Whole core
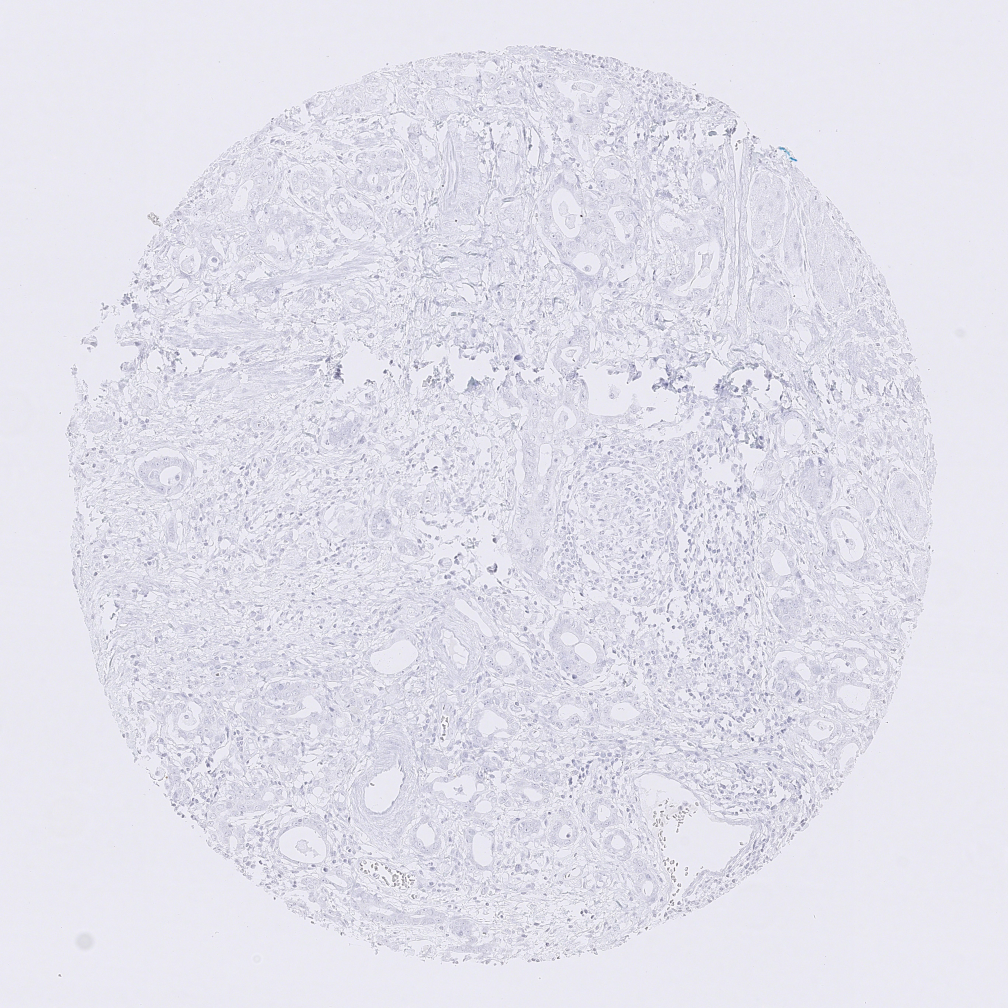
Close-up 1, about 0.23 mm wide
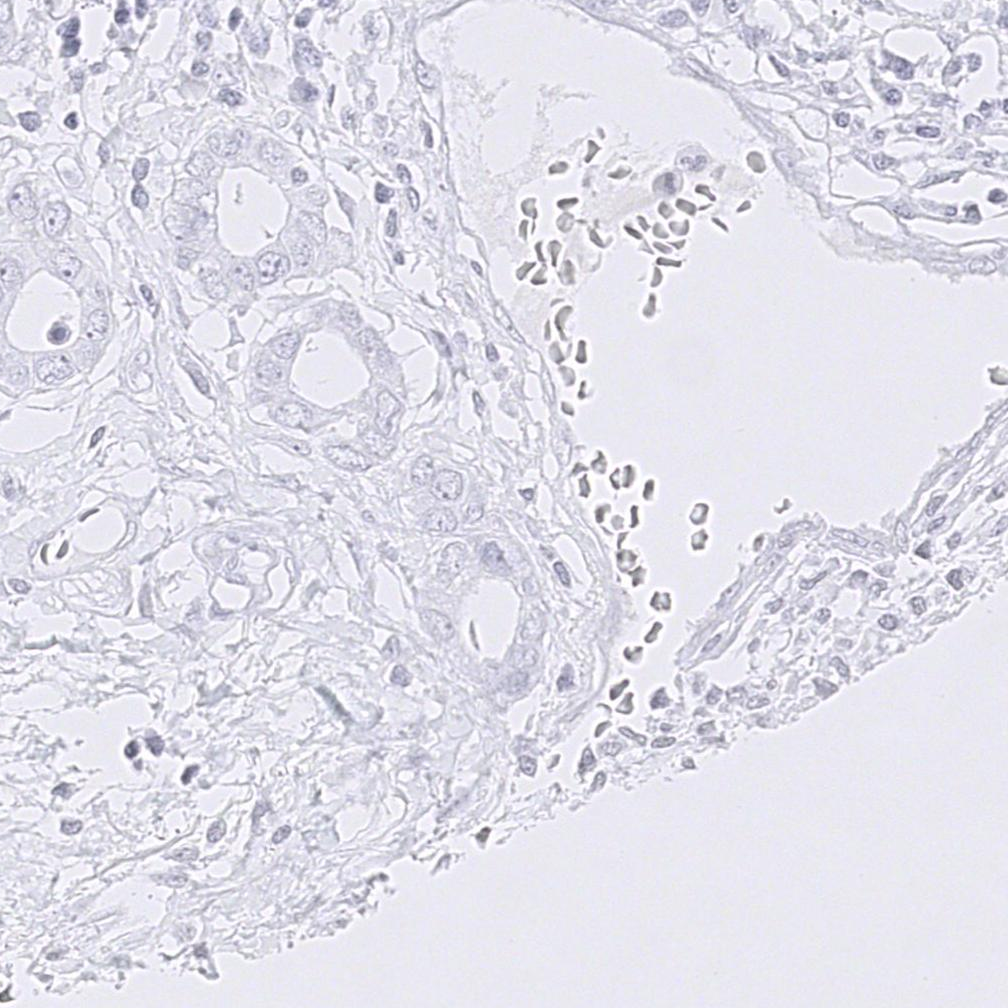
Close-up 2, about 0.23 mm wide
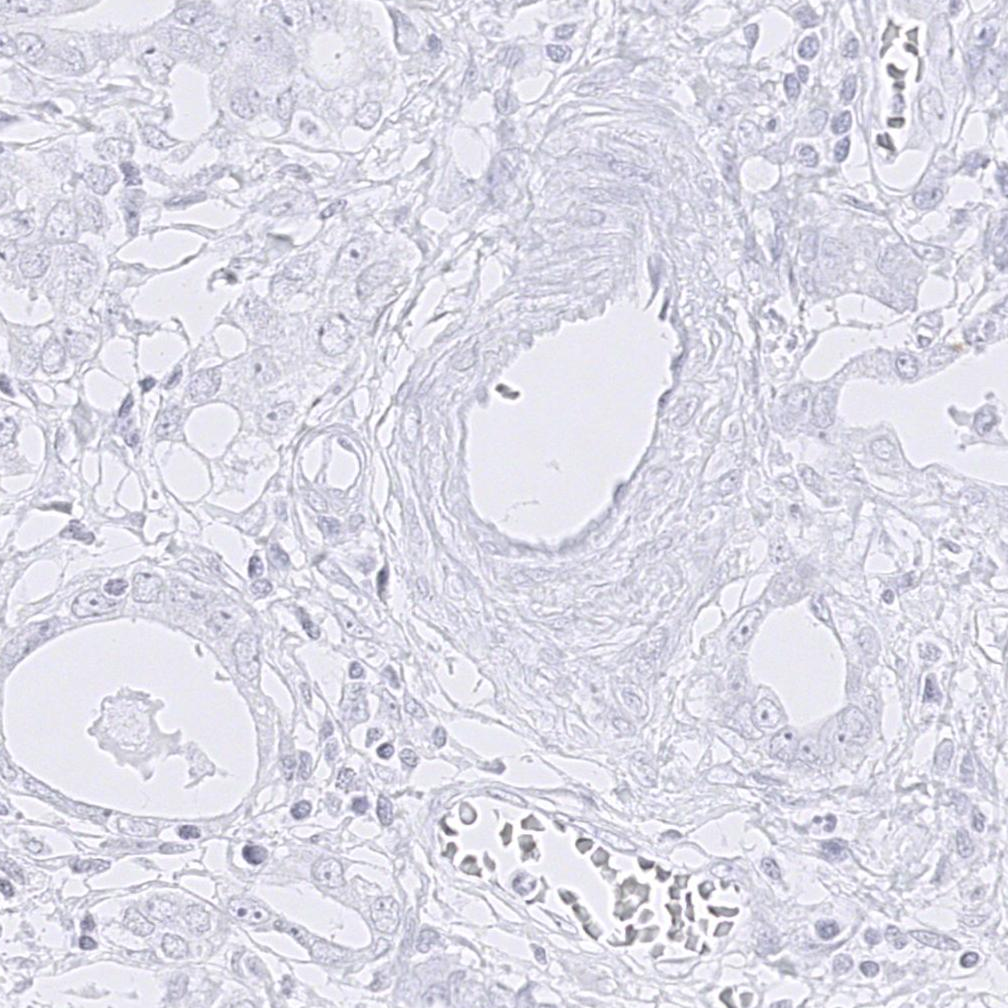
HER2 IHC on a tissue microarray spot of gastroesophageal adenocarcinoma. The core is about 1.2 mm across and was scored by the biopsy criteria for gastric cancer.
{"her2_ihc_score": "0", "interpretation": "negative"}